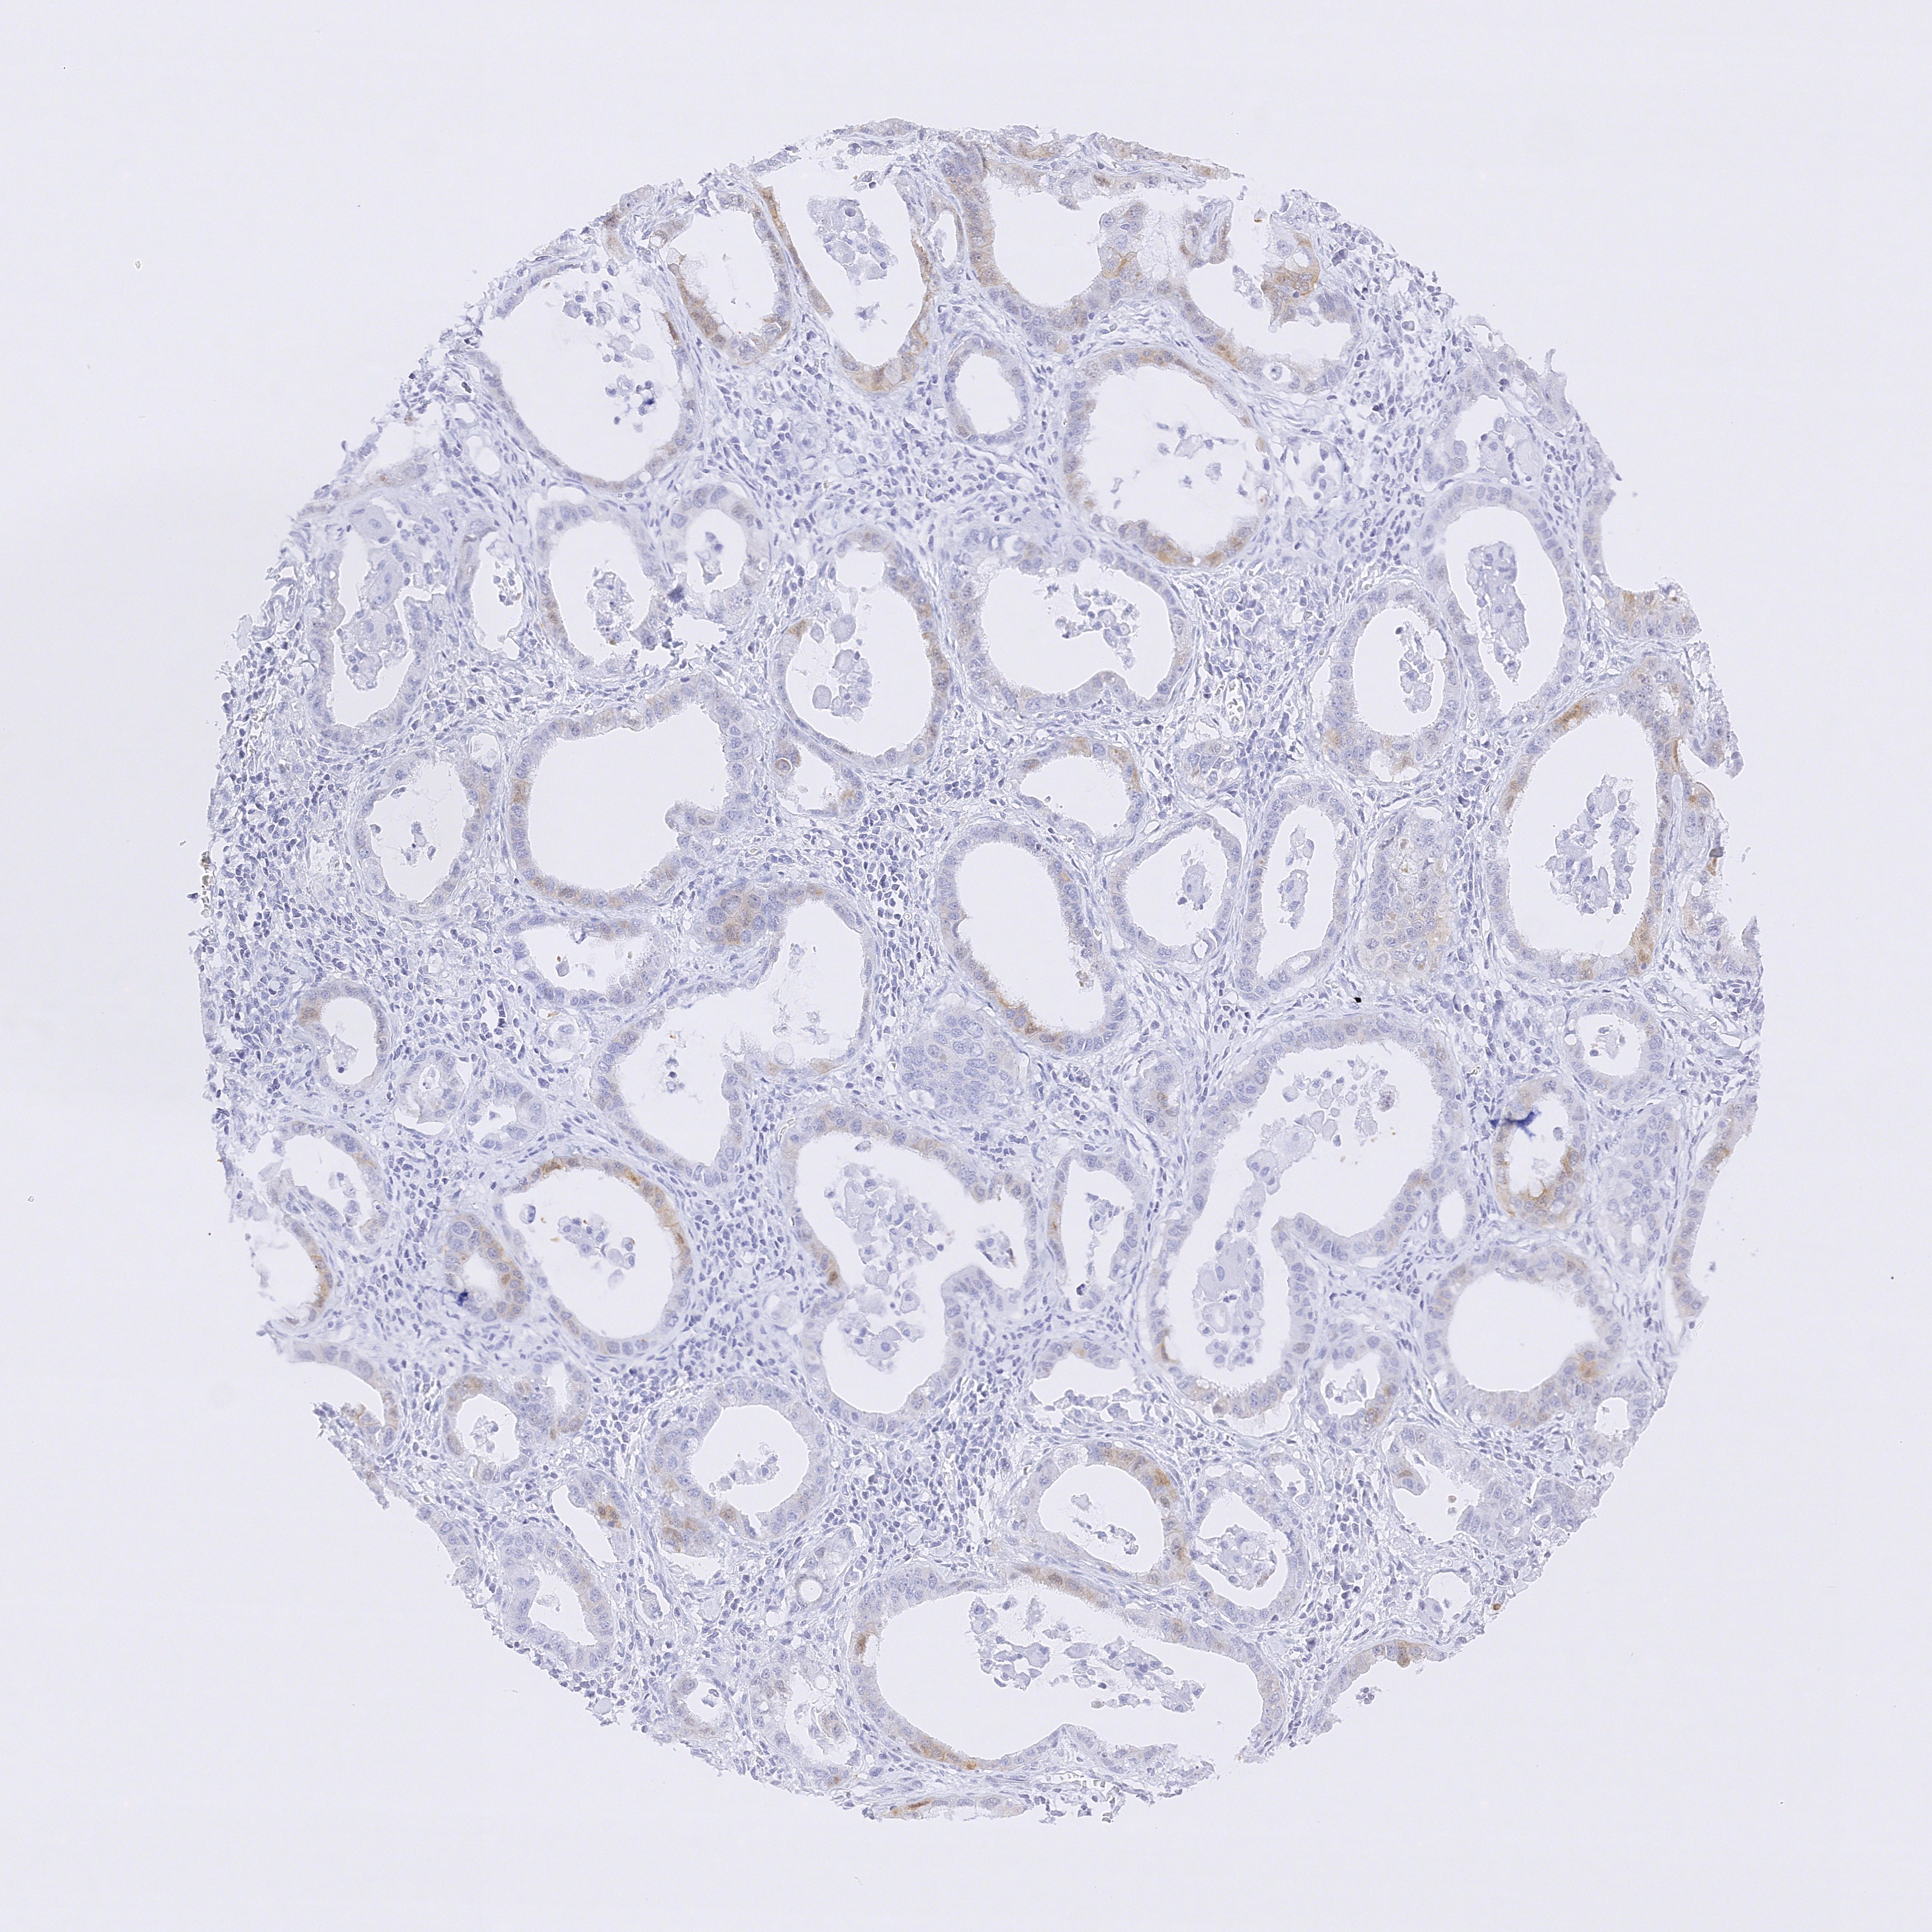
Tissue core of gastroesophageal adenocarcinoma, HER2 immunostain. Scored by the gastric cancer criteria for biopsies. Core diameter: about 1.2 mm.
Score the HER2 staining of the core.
IHC score 0, negative.